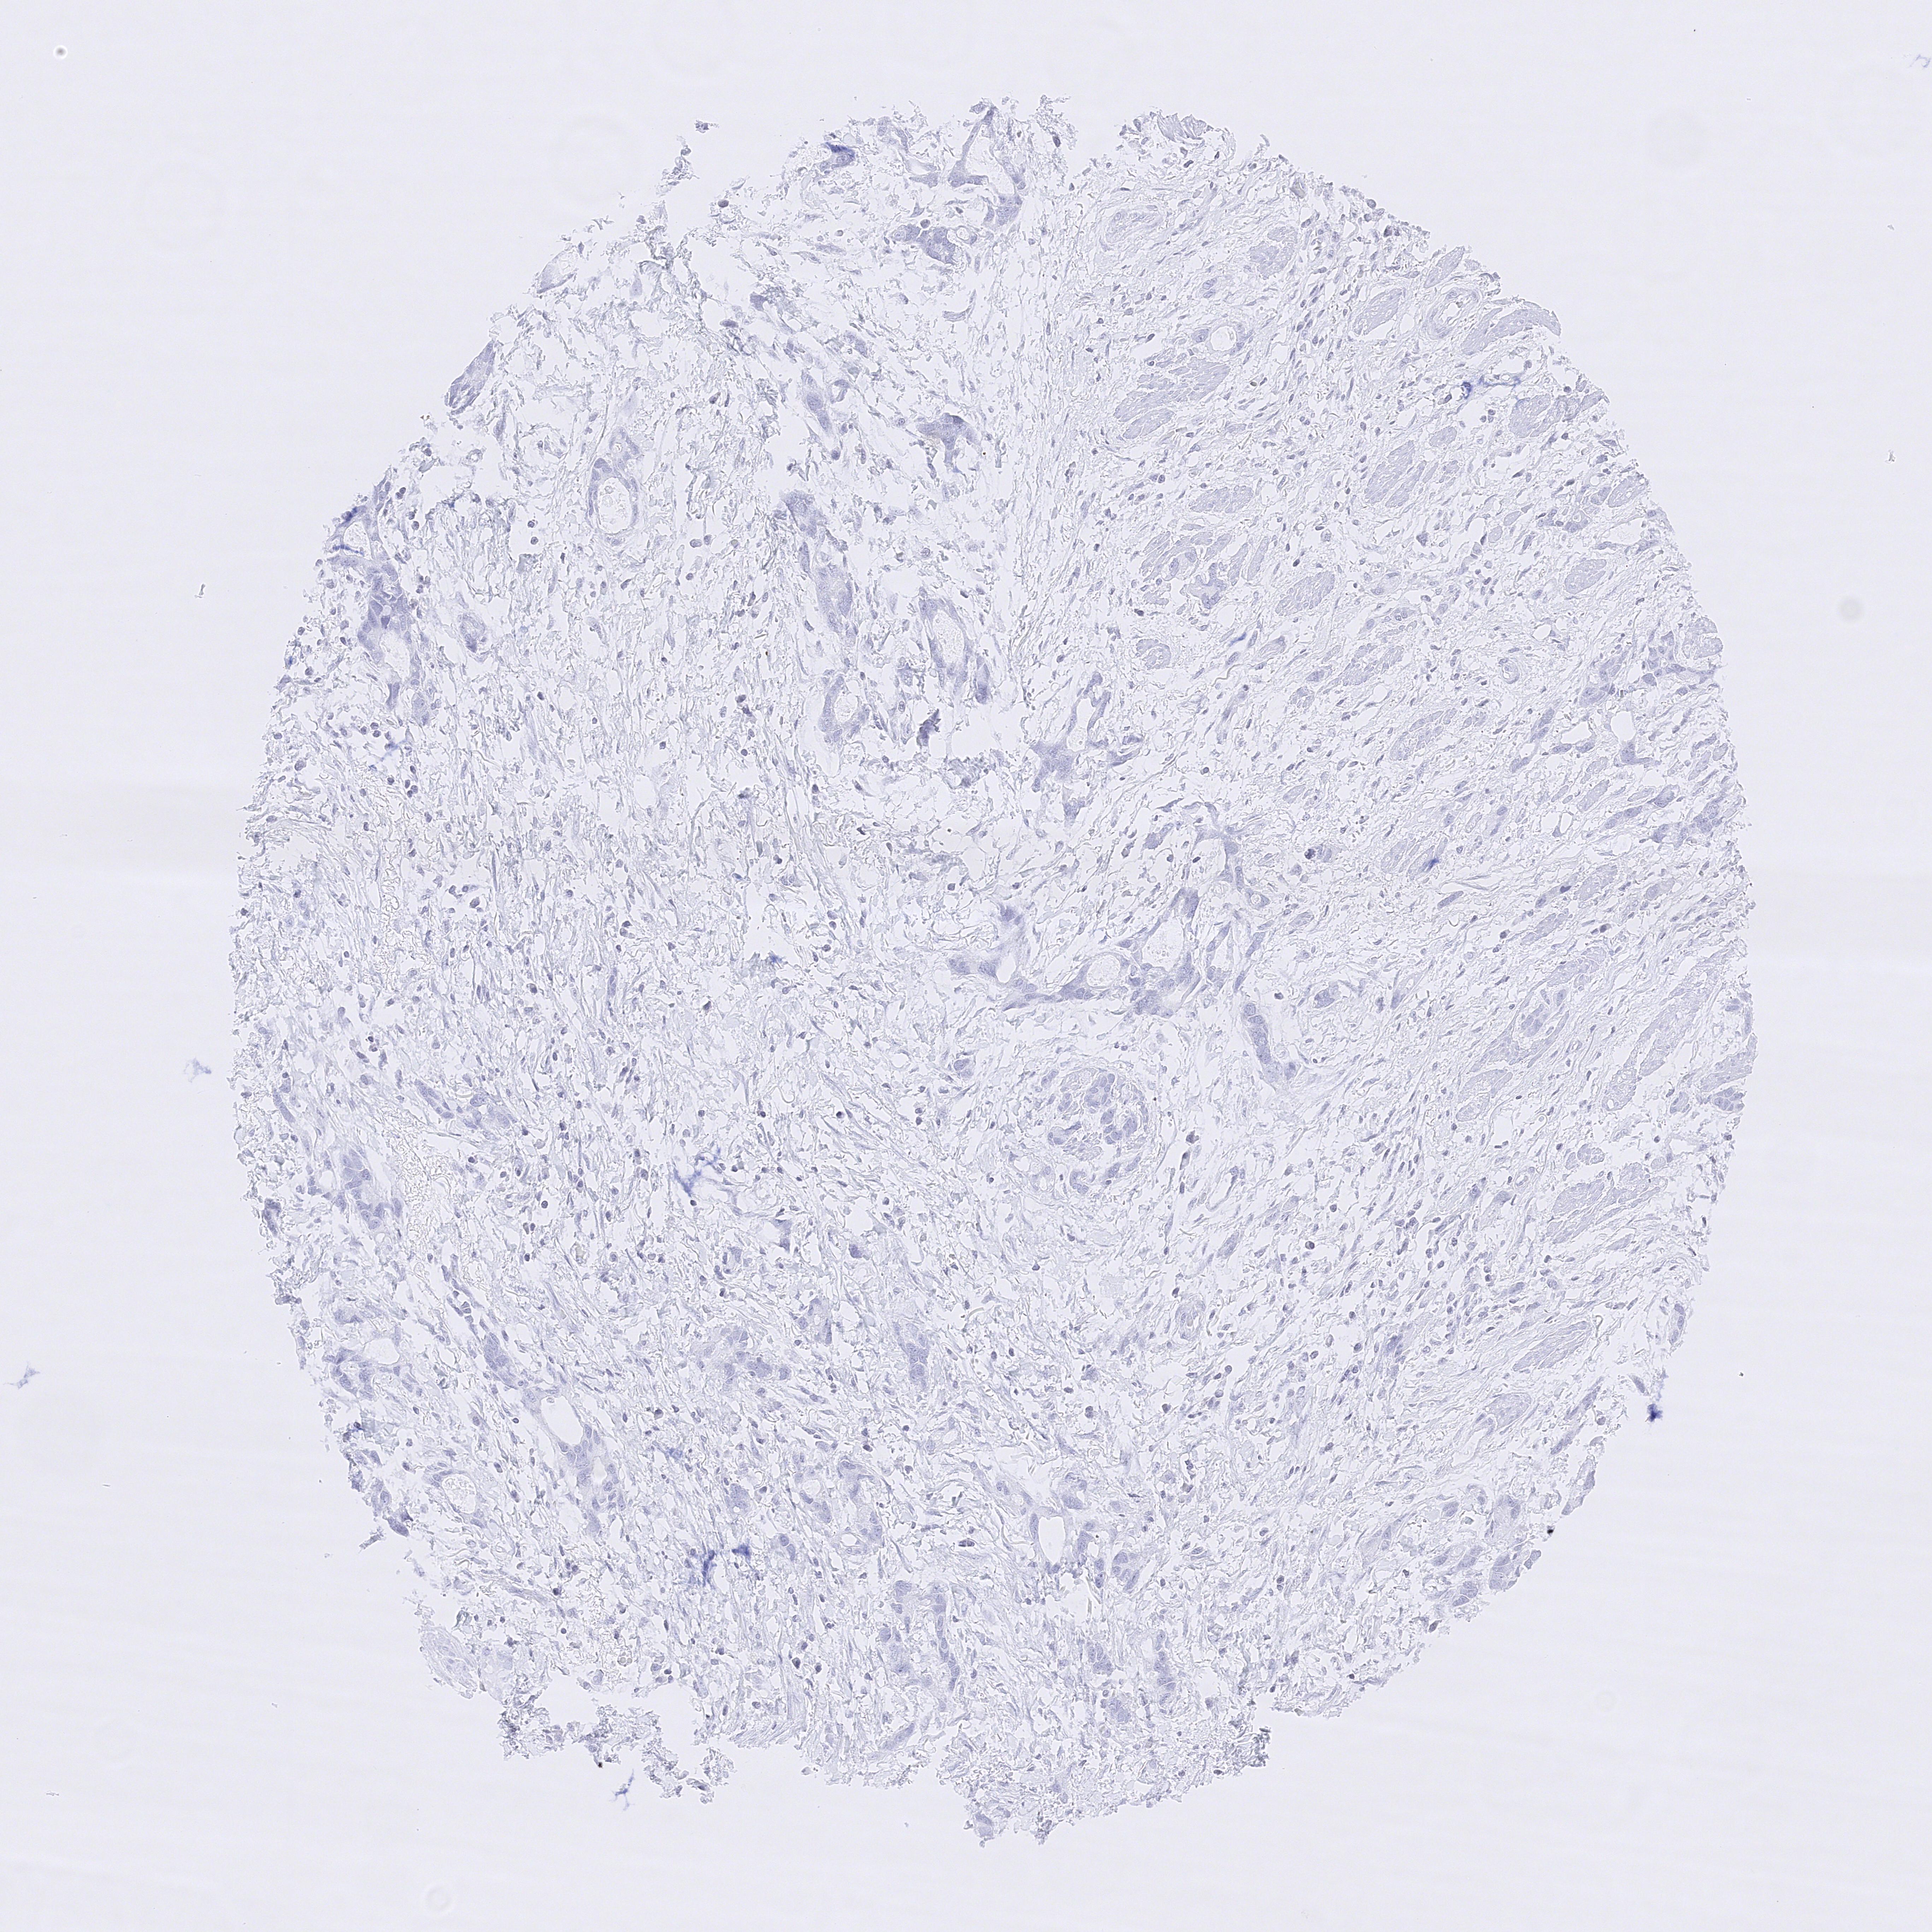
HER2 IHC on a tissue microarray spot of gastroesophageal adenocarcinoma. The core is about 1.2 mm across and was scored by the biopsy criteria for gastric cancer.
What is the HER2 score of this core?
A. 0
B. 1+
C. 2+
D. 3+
A. 0